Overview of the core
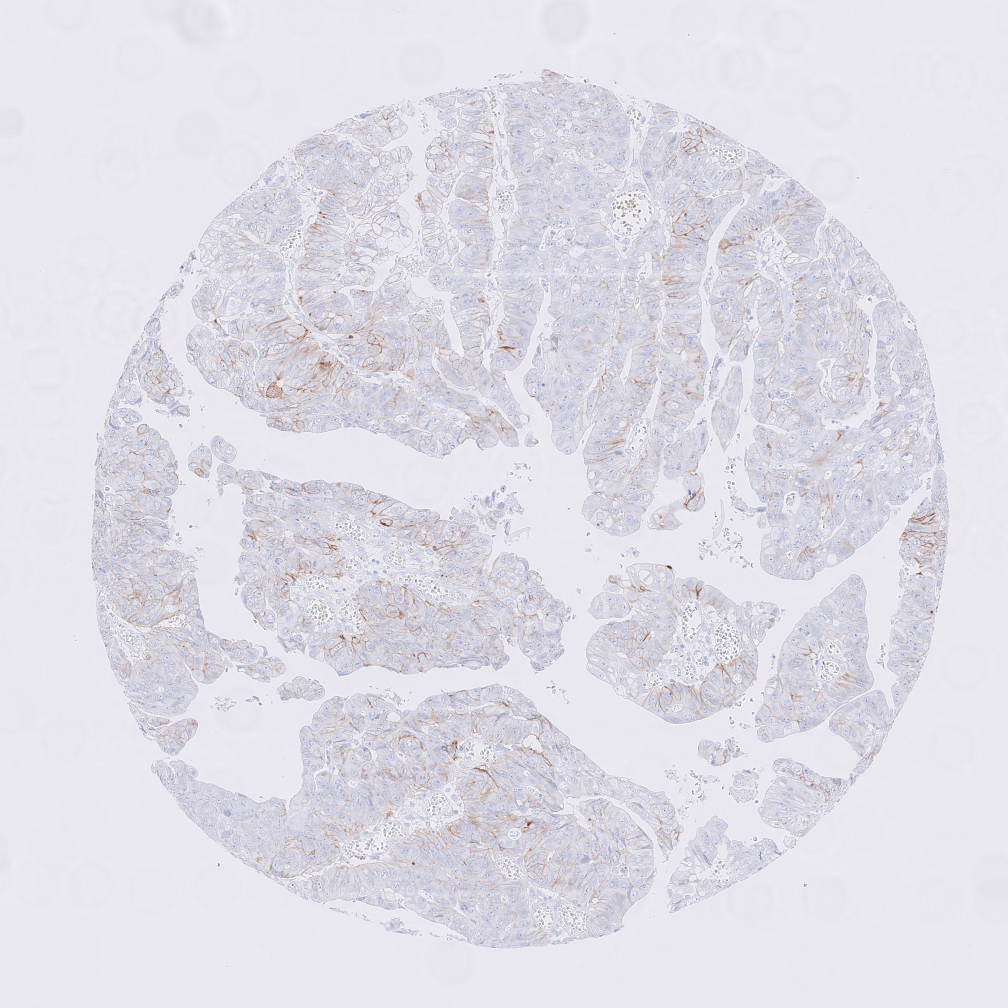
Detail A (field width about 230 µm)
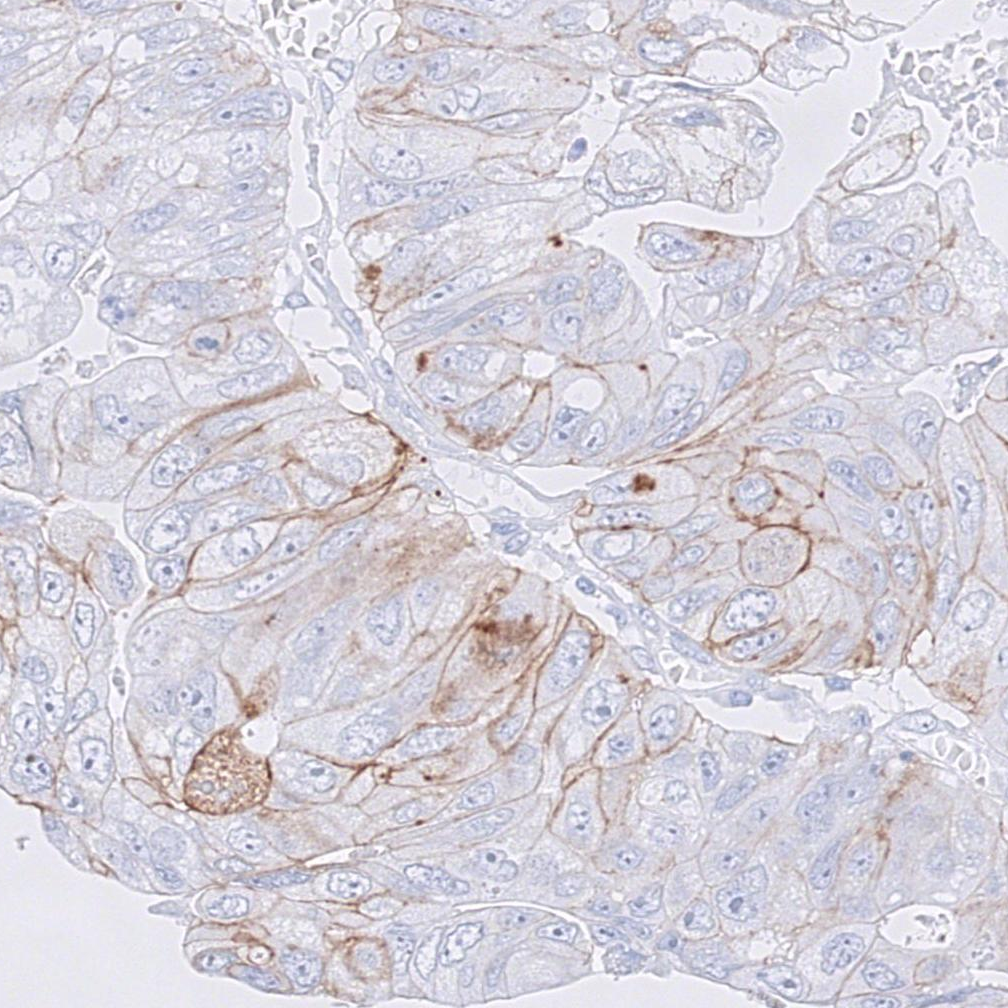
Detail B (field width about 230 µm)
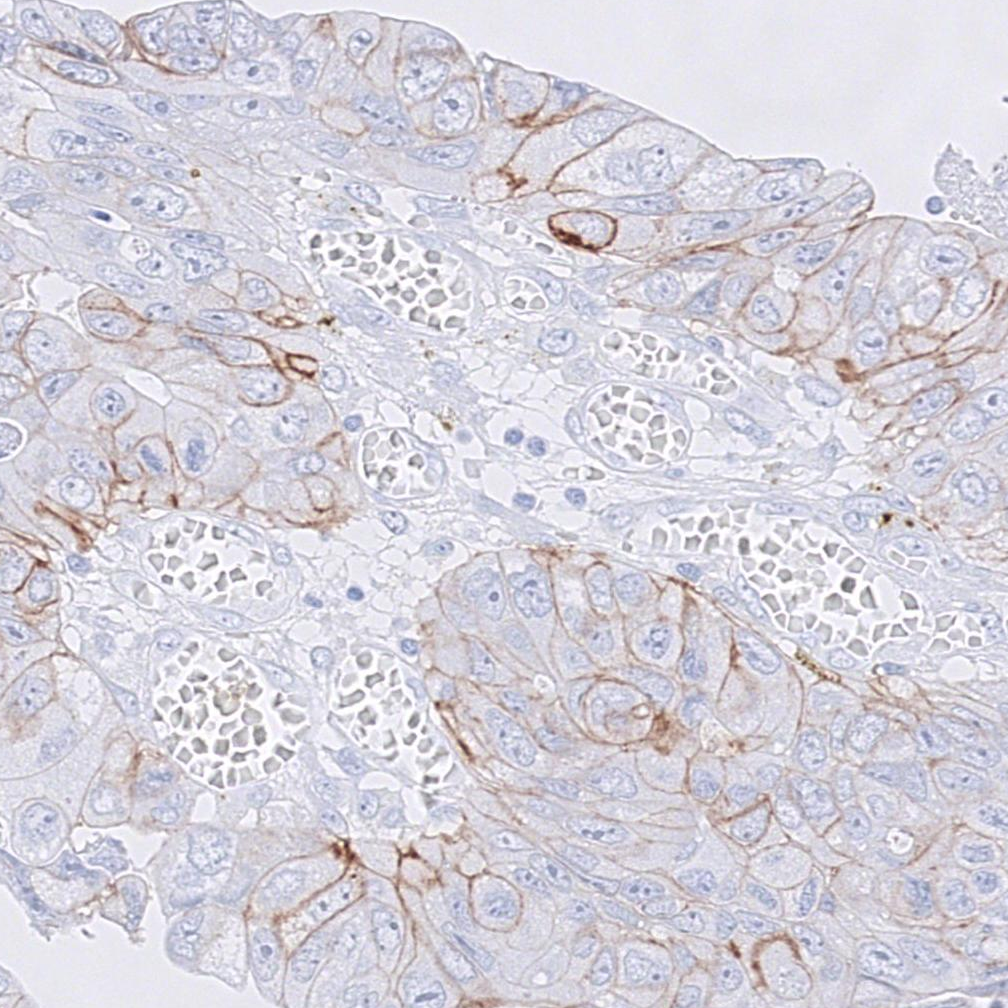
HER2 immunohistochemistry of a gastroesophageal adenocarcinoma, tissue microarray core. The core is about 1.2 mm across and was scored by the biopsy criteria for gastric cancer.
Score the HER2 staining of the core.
Score 2+, which is equivocal.
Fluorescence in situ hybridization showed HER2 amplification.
IHC 2+ with this result gives a final HER2 status of positive.